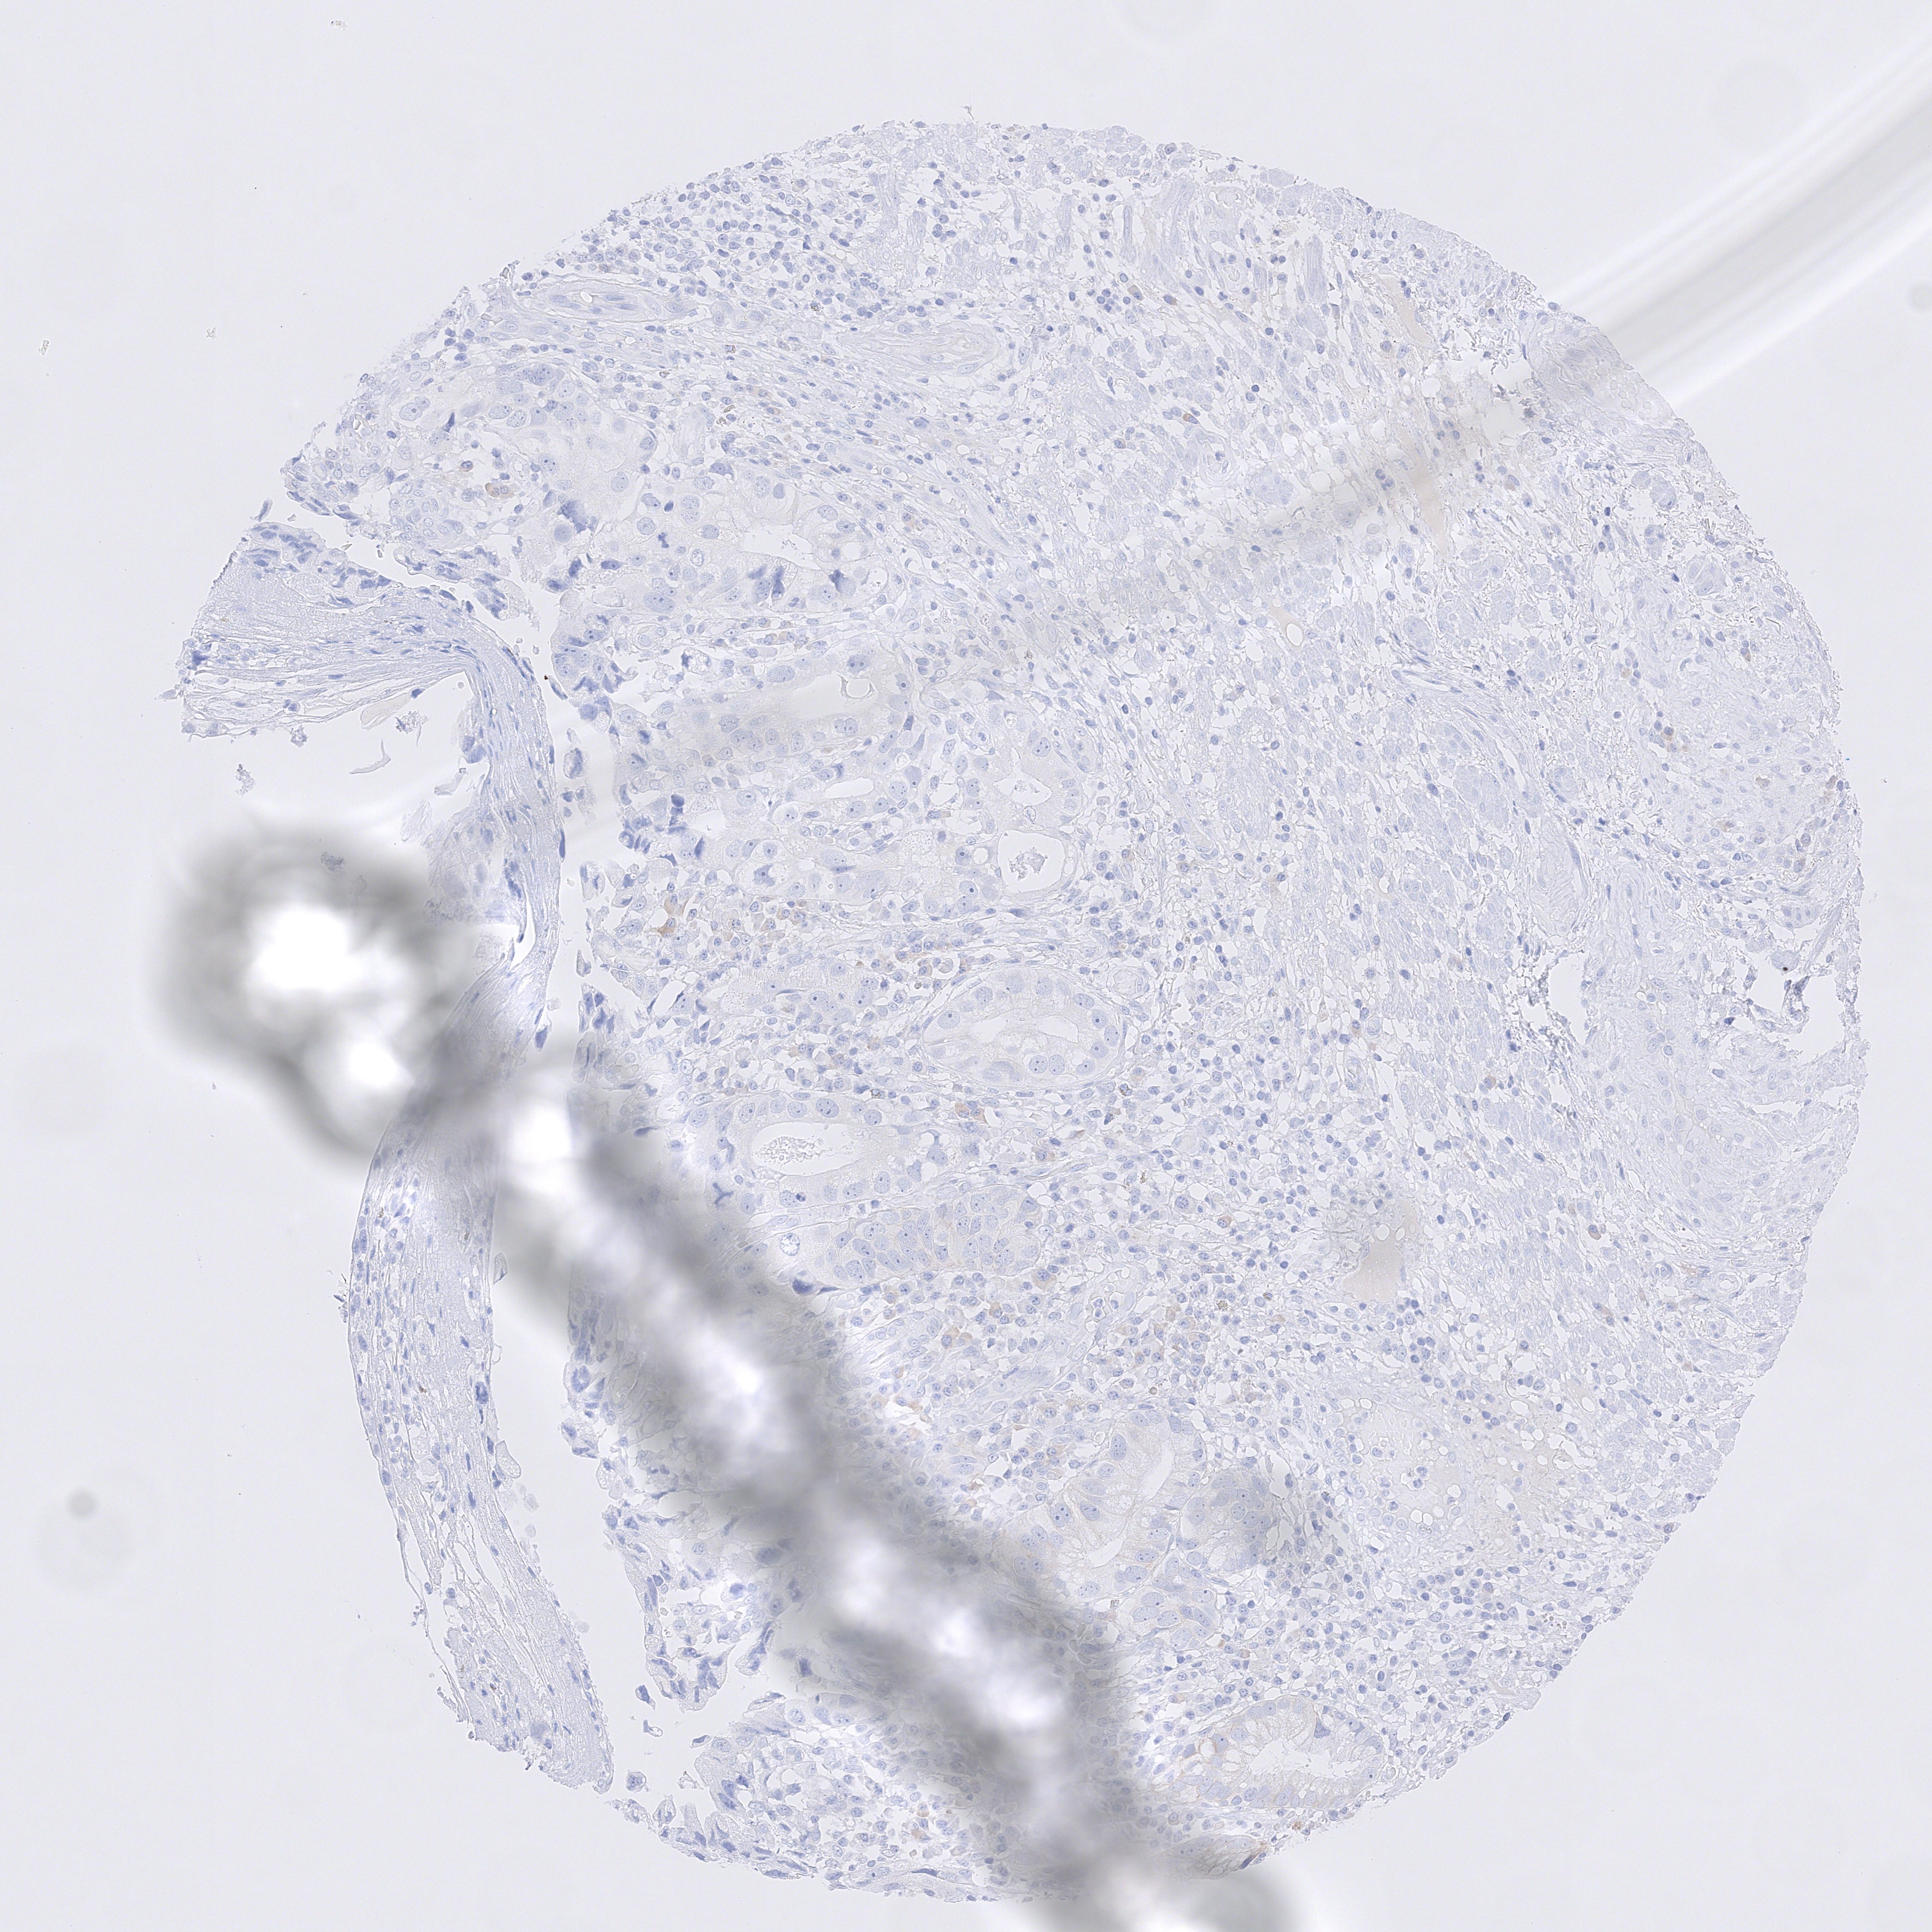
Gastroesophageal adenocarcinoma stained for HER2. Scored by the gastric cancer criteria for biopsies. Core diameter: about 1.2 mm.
{"her2_status": "negative"}